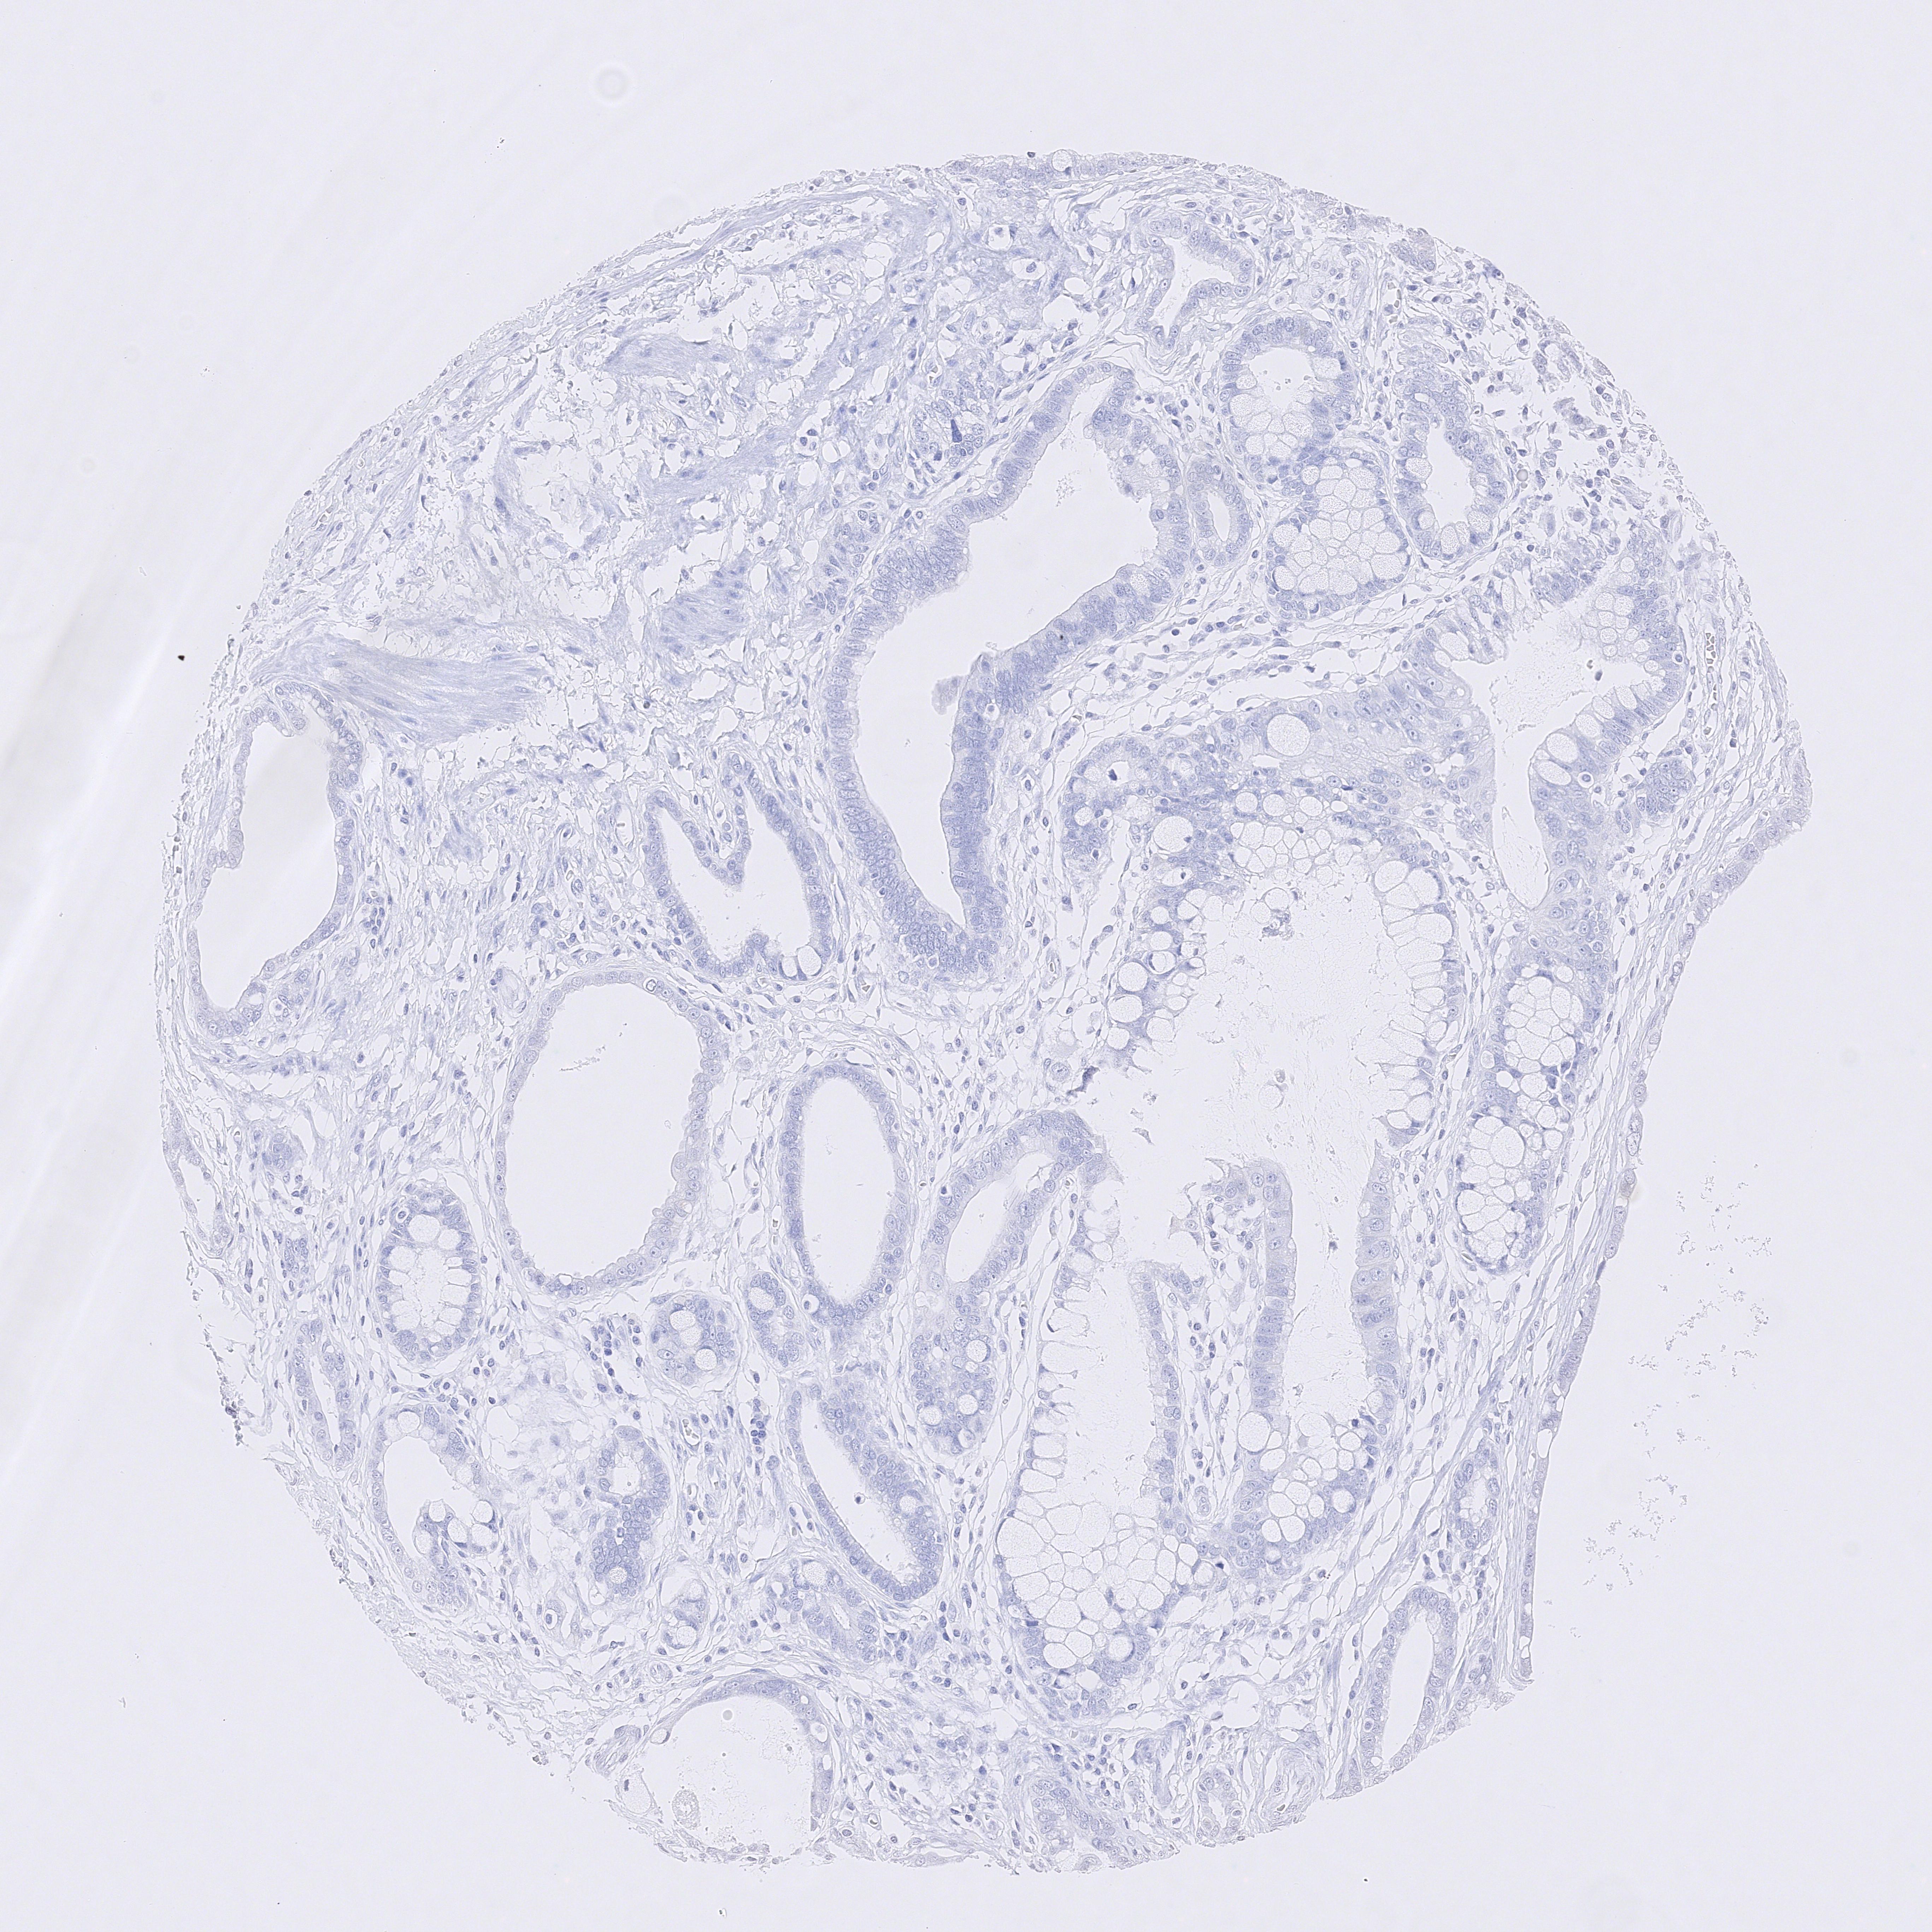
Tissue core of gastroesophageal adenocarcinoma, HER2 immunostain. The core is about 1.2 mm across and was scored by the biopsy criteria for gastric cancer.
HER2 IHC score 0, negative.